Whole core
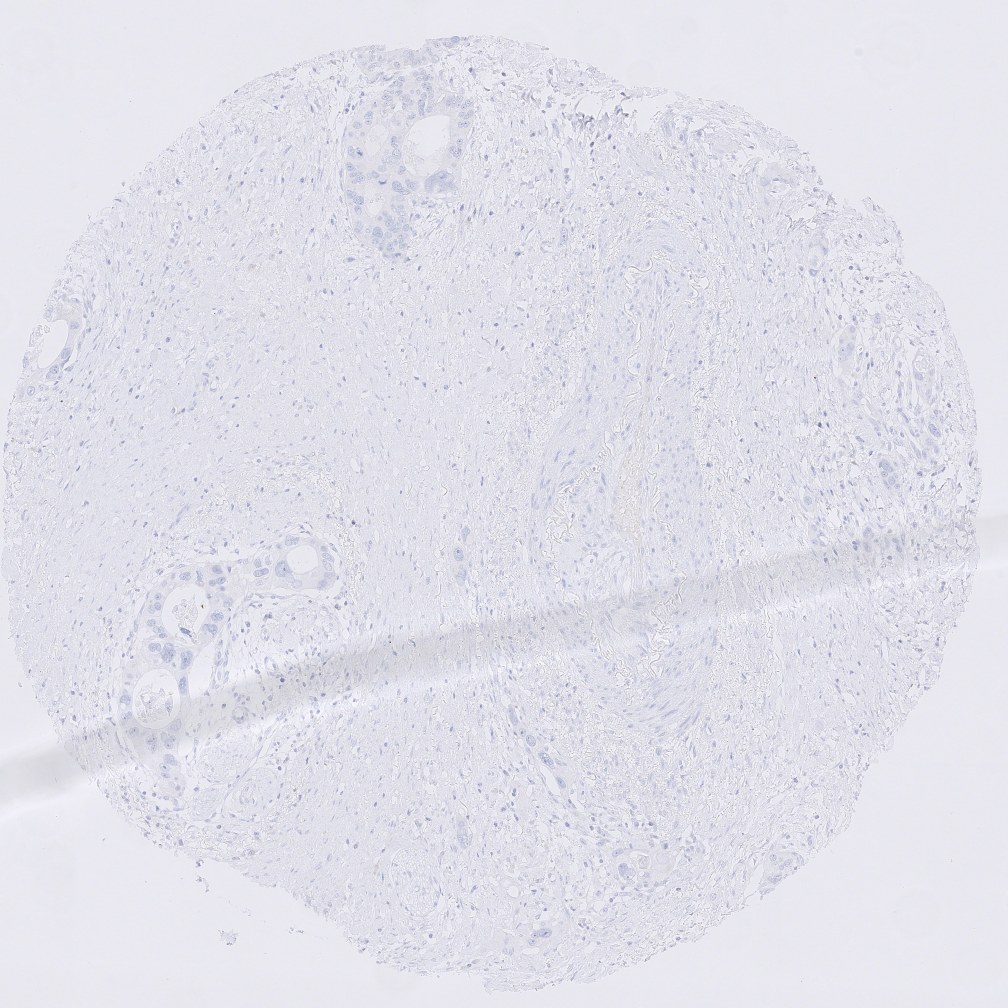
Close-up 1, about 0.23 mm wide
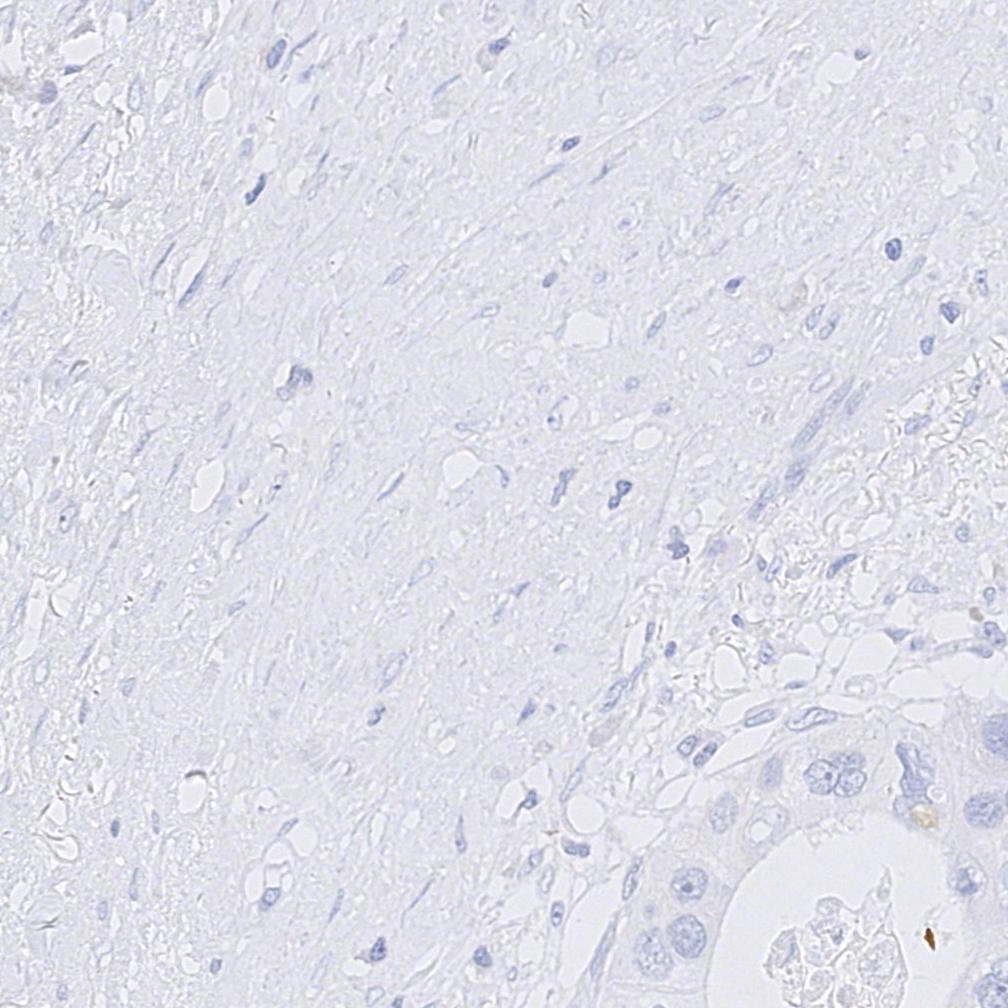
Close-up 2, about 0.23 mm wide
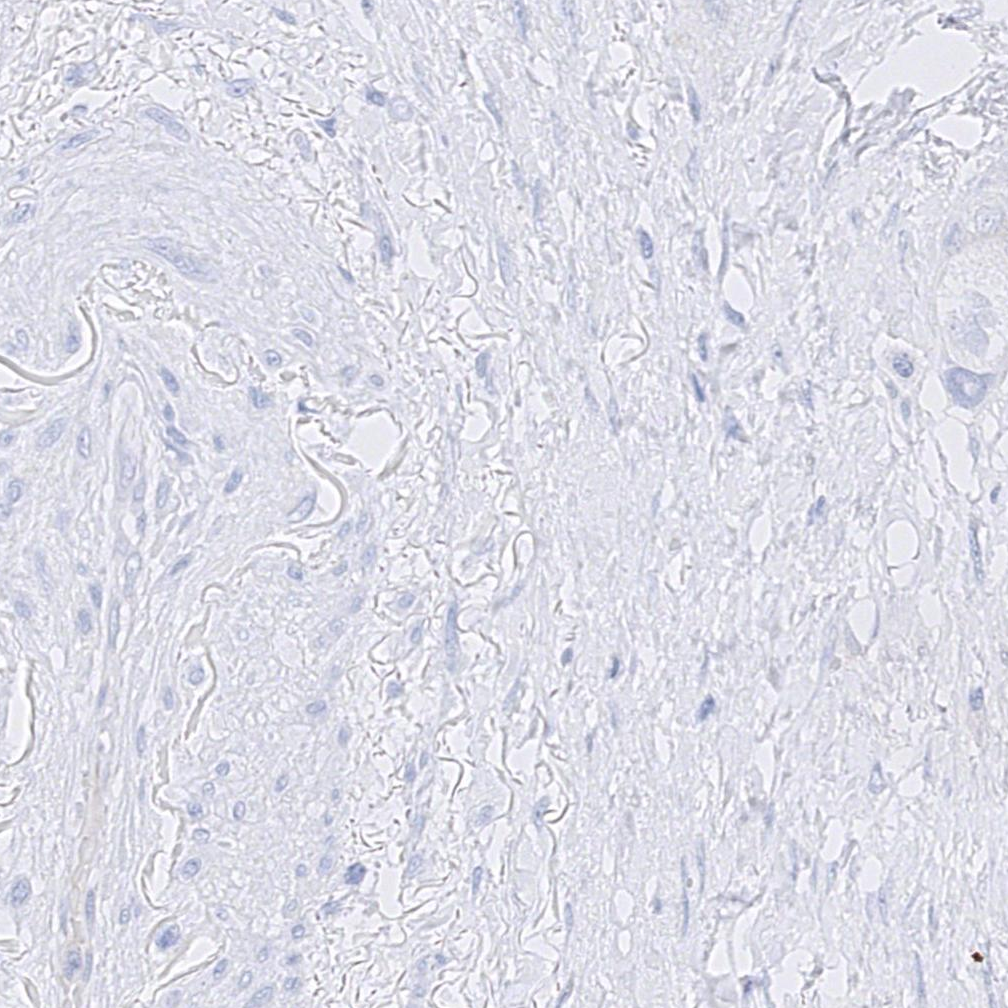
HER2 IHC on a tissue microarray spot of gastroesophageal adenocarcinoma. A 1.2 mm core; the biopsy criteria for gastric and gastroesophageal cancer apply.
HER2 status: negative.